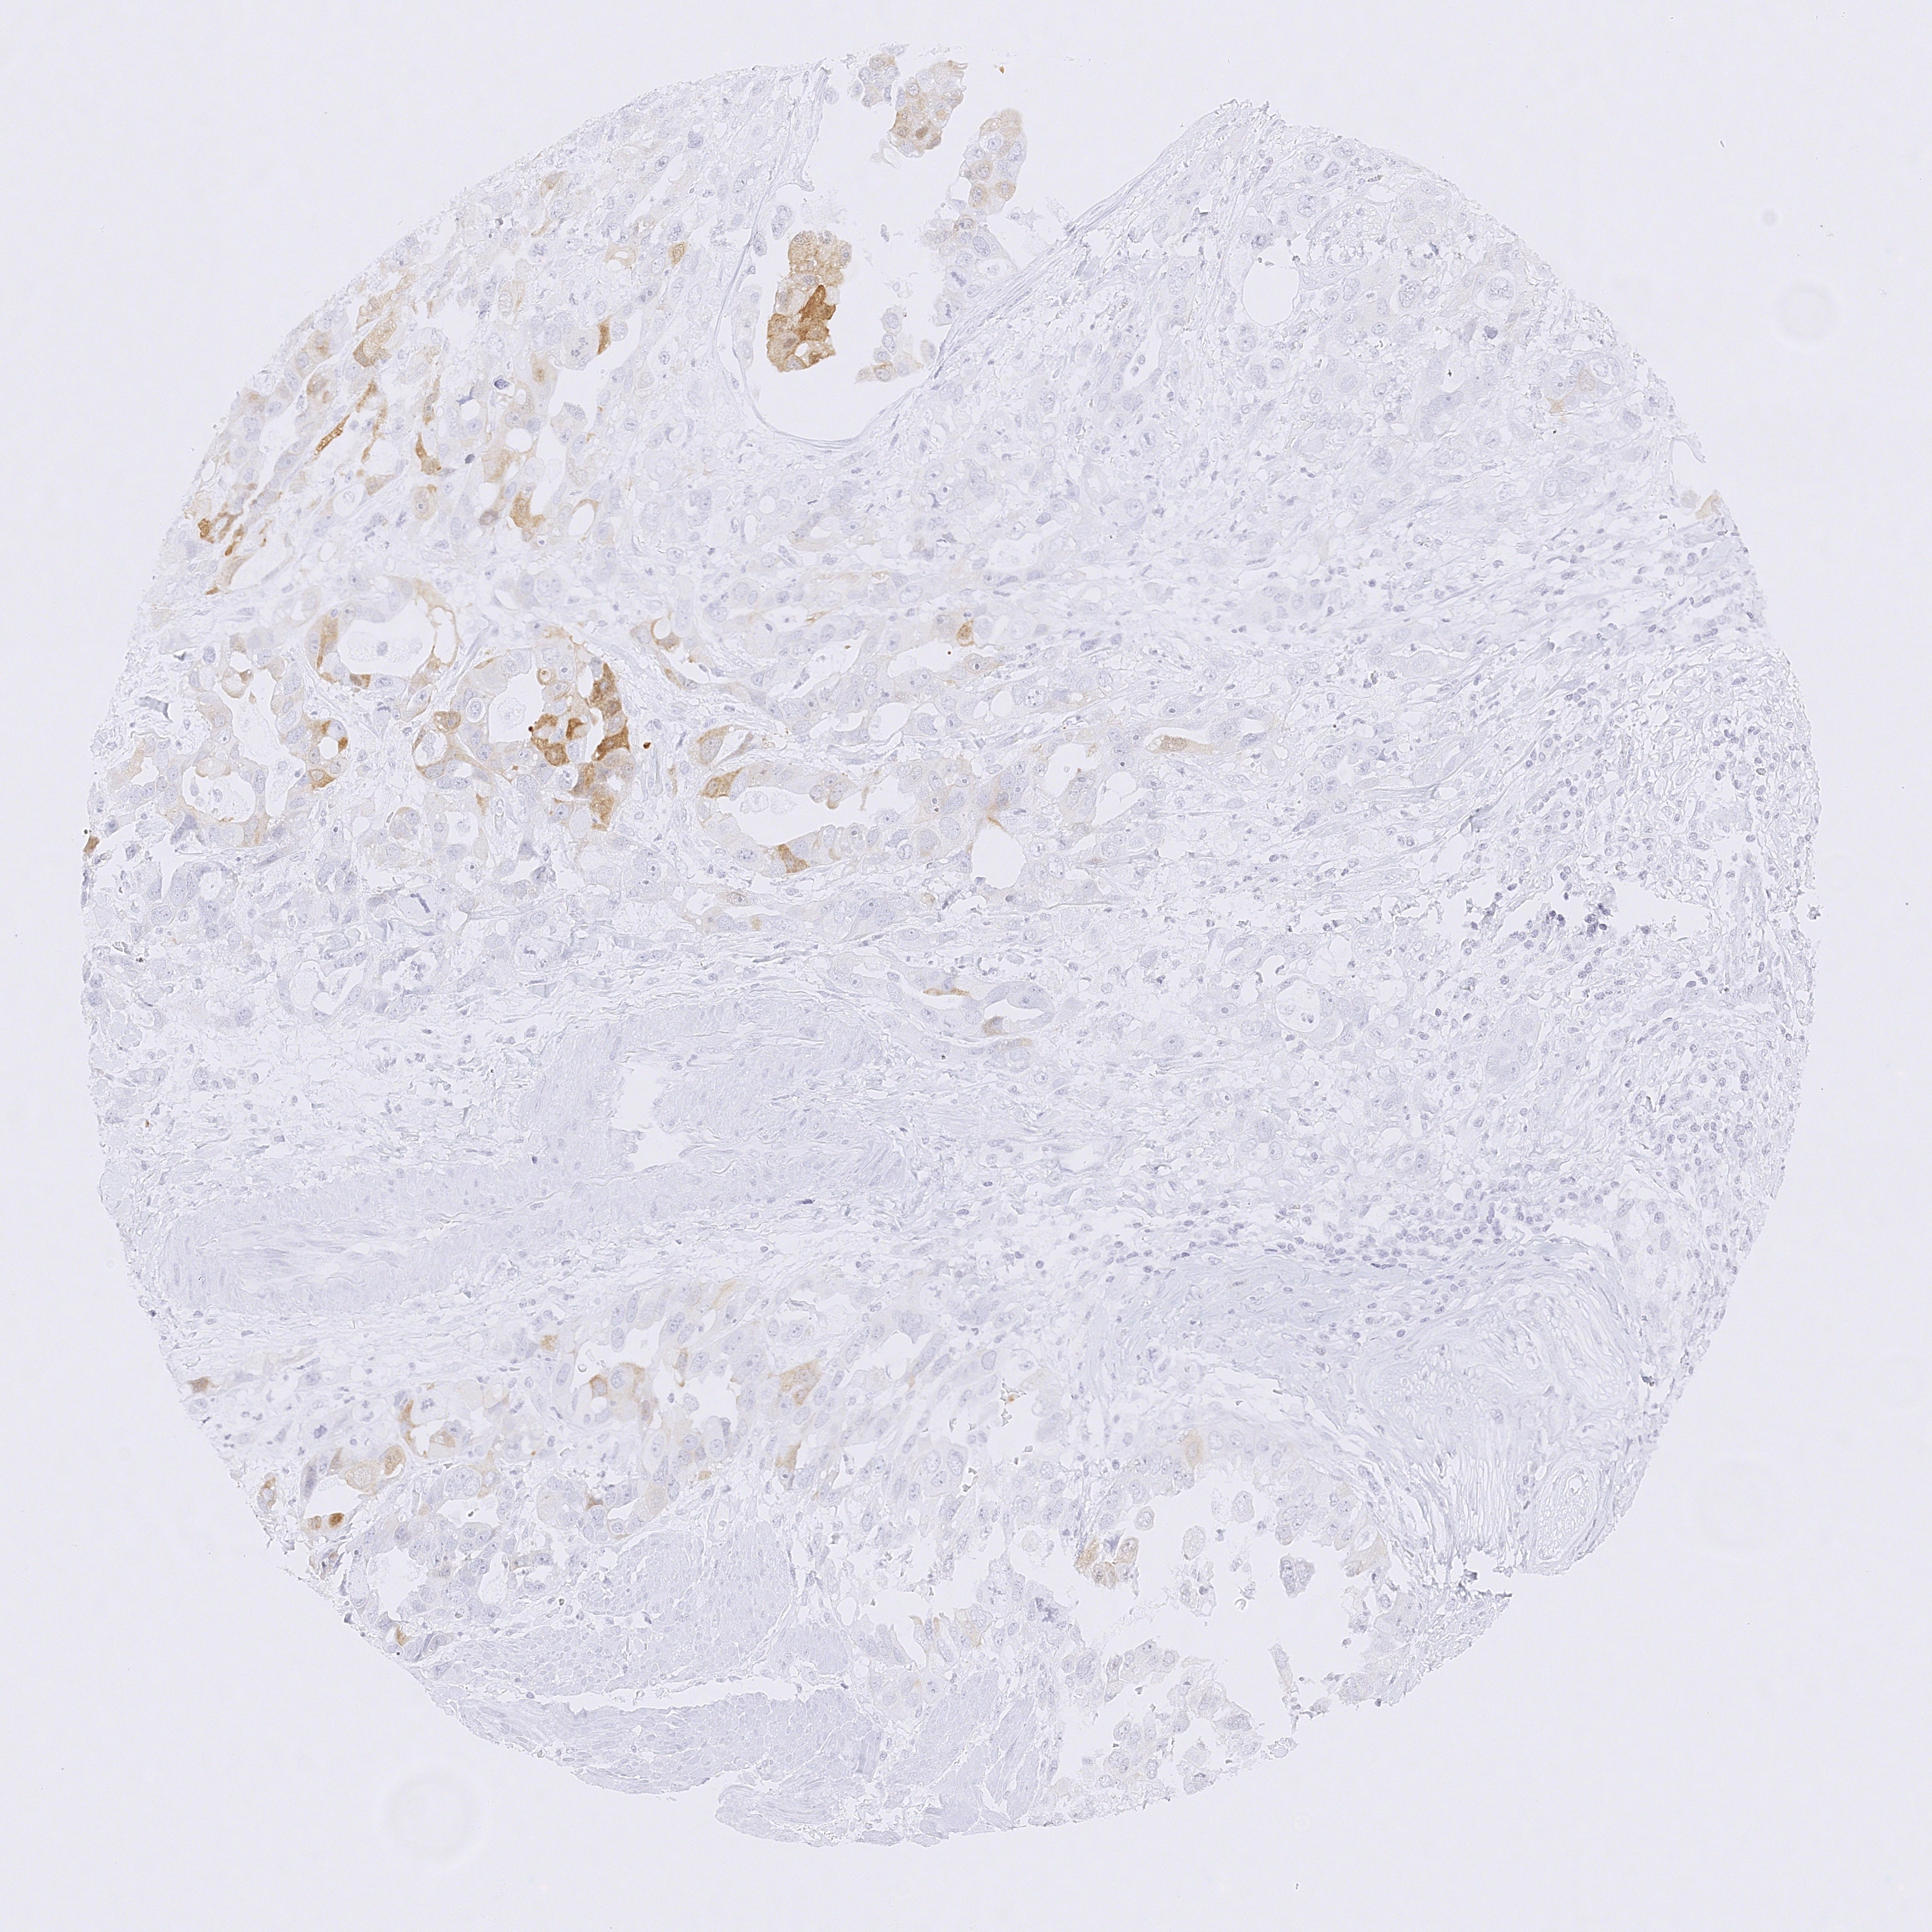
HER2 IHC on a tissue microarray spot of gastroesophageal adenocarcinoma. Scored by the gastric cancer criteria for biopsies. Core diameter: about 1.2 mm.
HER2 score: 1+
Interpretation: negative